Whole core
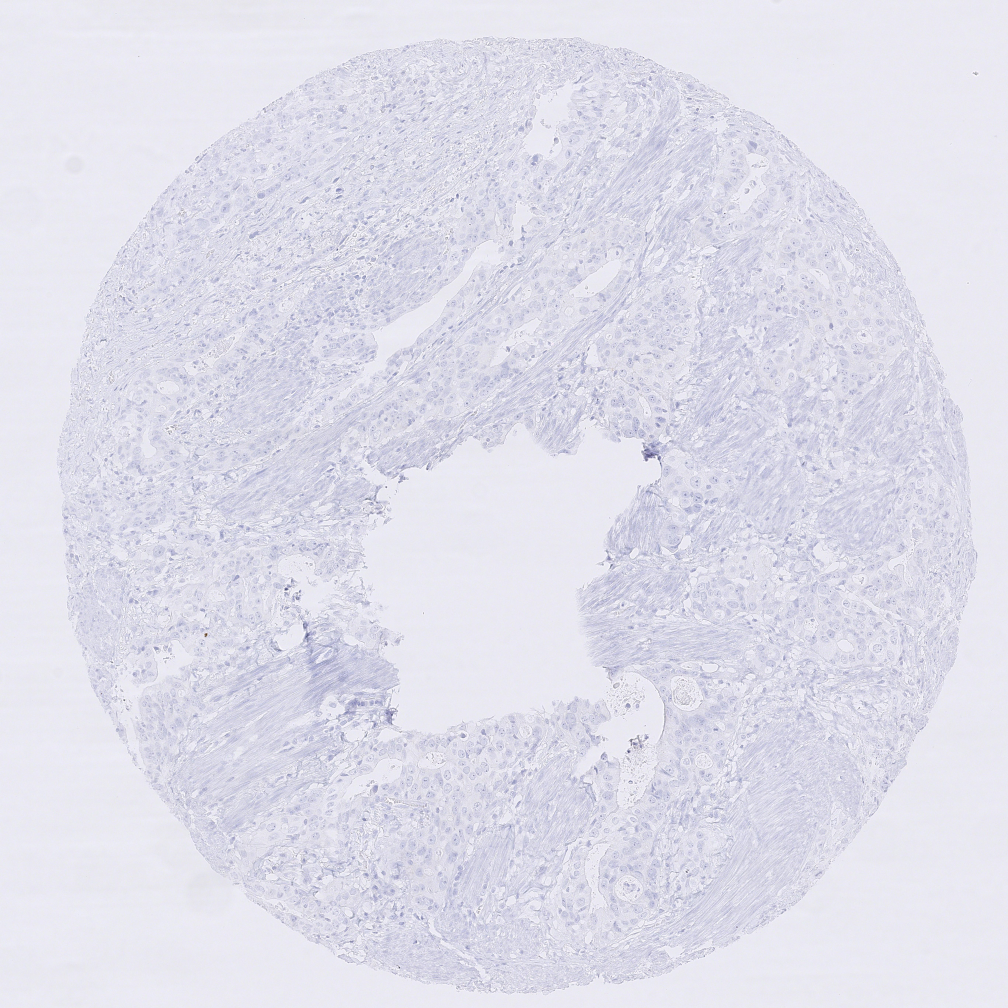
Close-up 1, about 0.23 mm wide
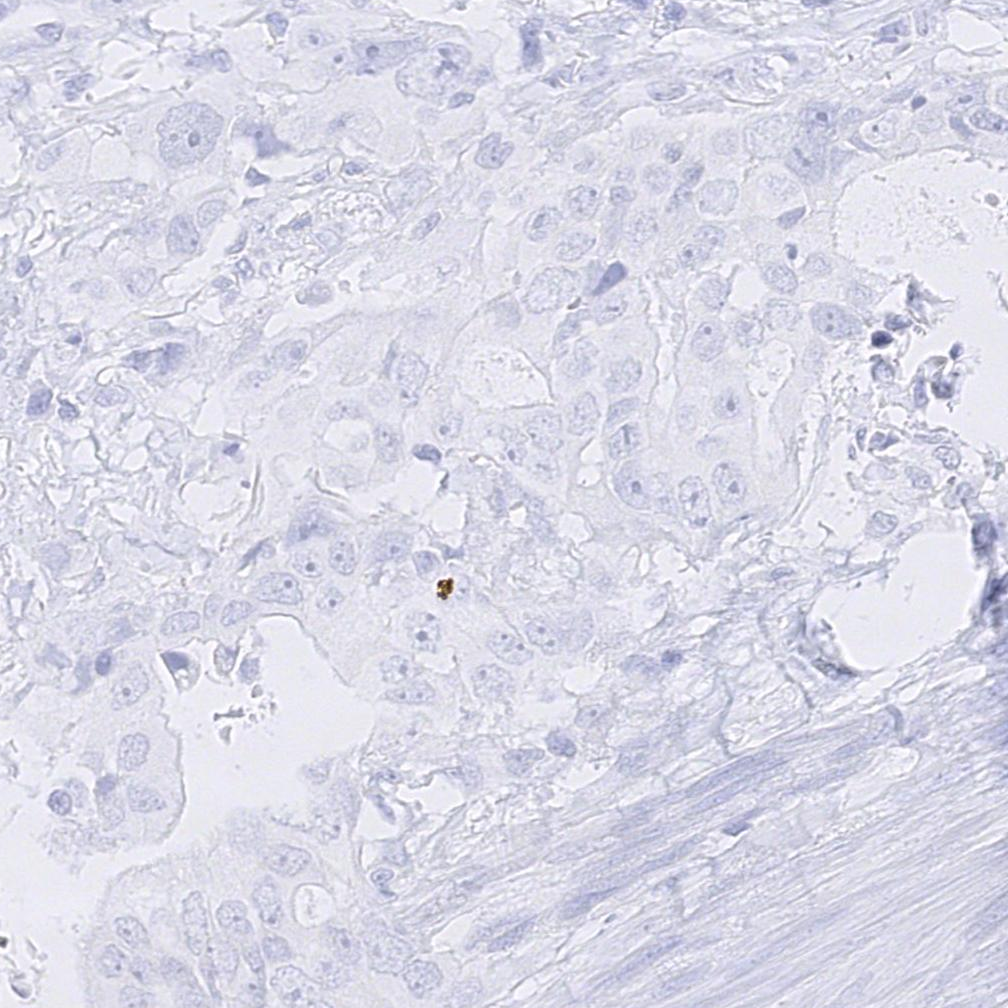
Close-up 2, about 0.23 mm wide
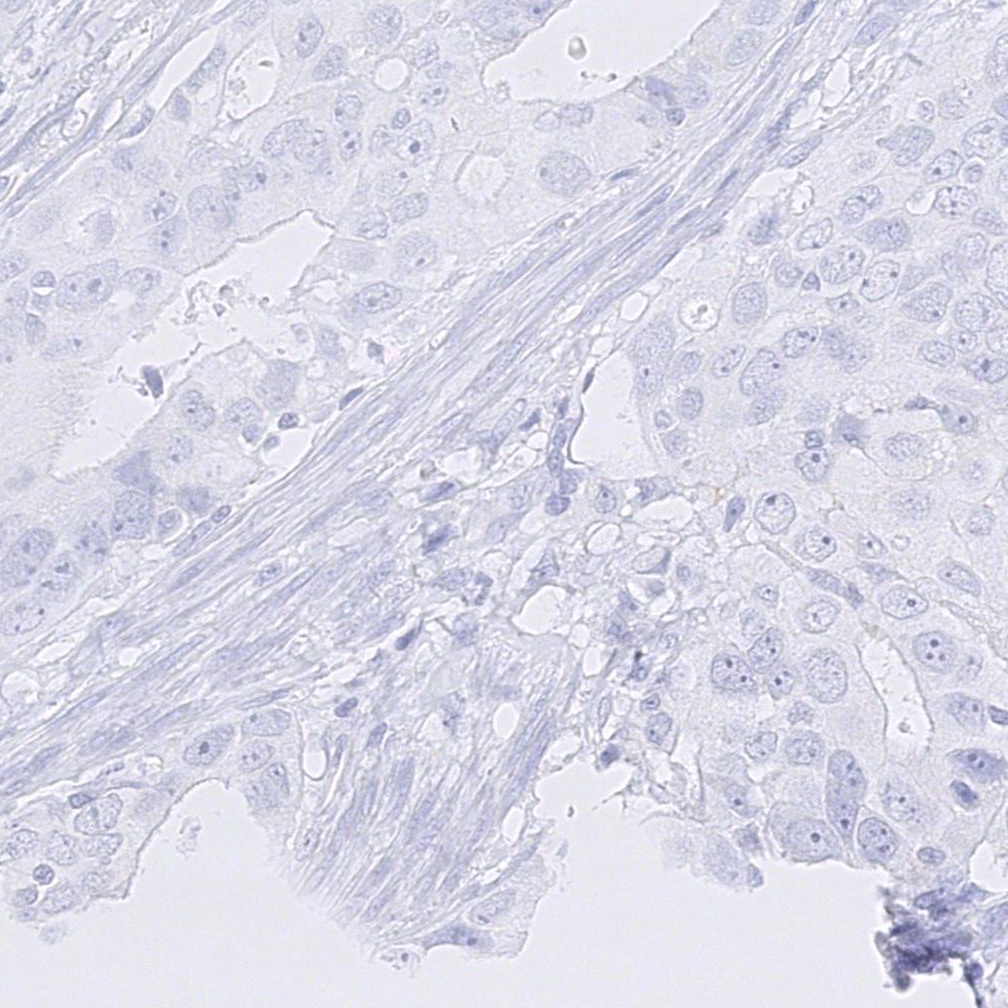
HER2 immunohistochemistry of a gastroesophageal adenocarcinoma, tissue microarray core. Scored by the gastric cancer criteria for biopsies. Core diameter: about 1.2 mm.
{"her2_score": "0", "interpretation": "negative"}